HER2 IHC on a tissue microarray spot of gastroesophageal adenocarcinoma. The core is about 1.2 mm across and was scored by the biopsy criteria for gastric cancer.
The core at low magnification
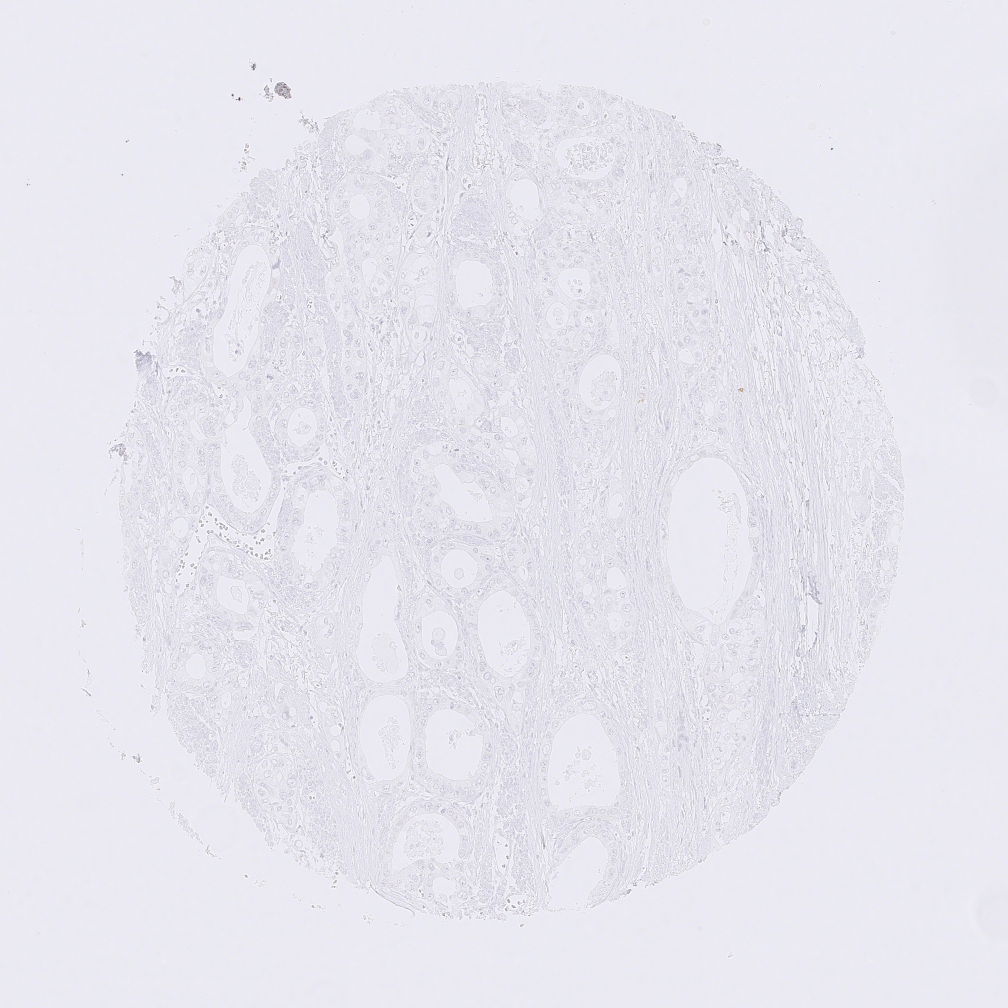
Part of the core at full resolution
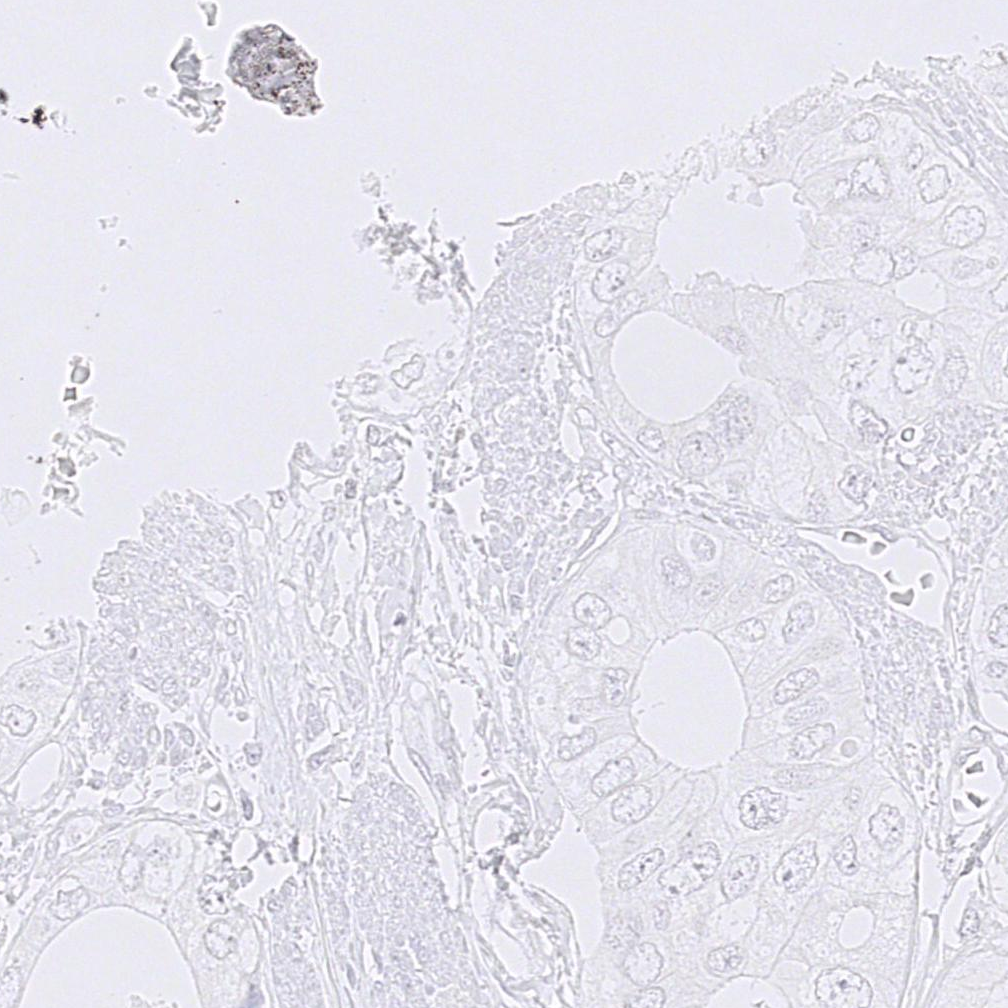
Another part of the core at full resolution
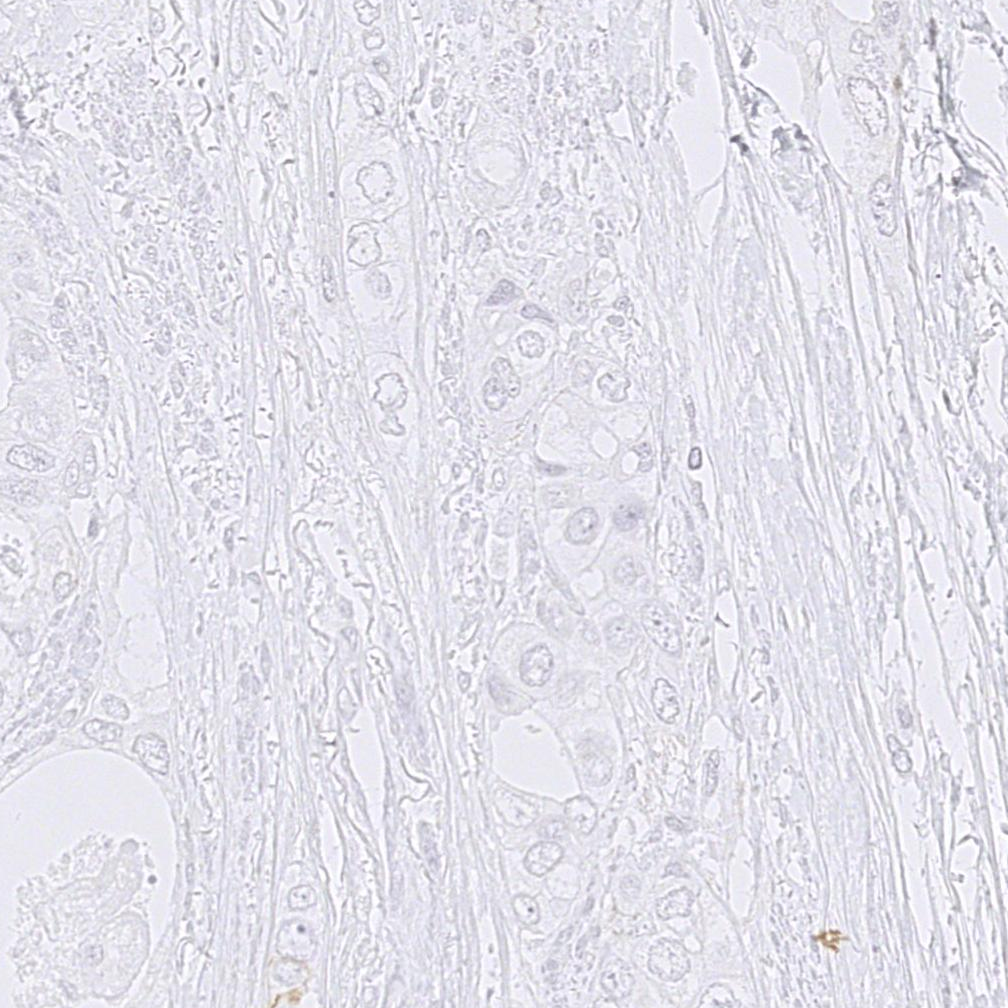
IHC score: 0
Interpretation: negative